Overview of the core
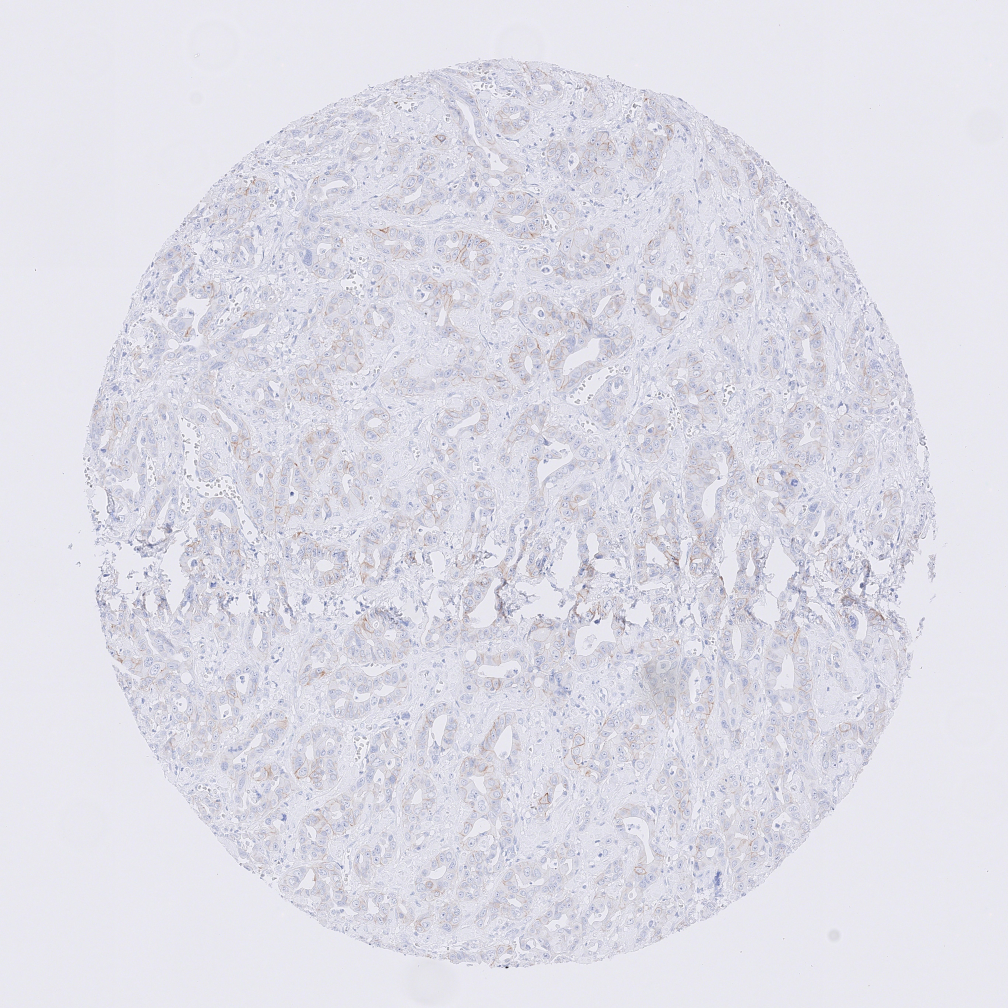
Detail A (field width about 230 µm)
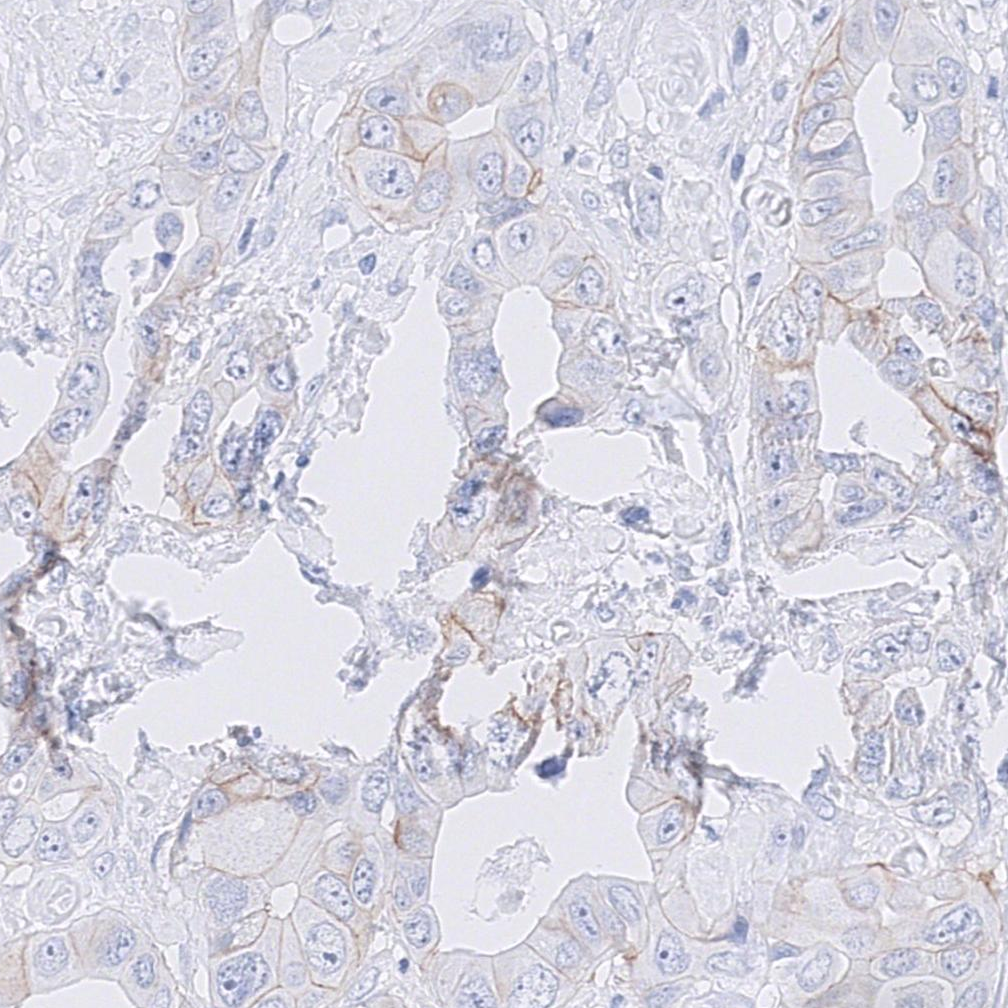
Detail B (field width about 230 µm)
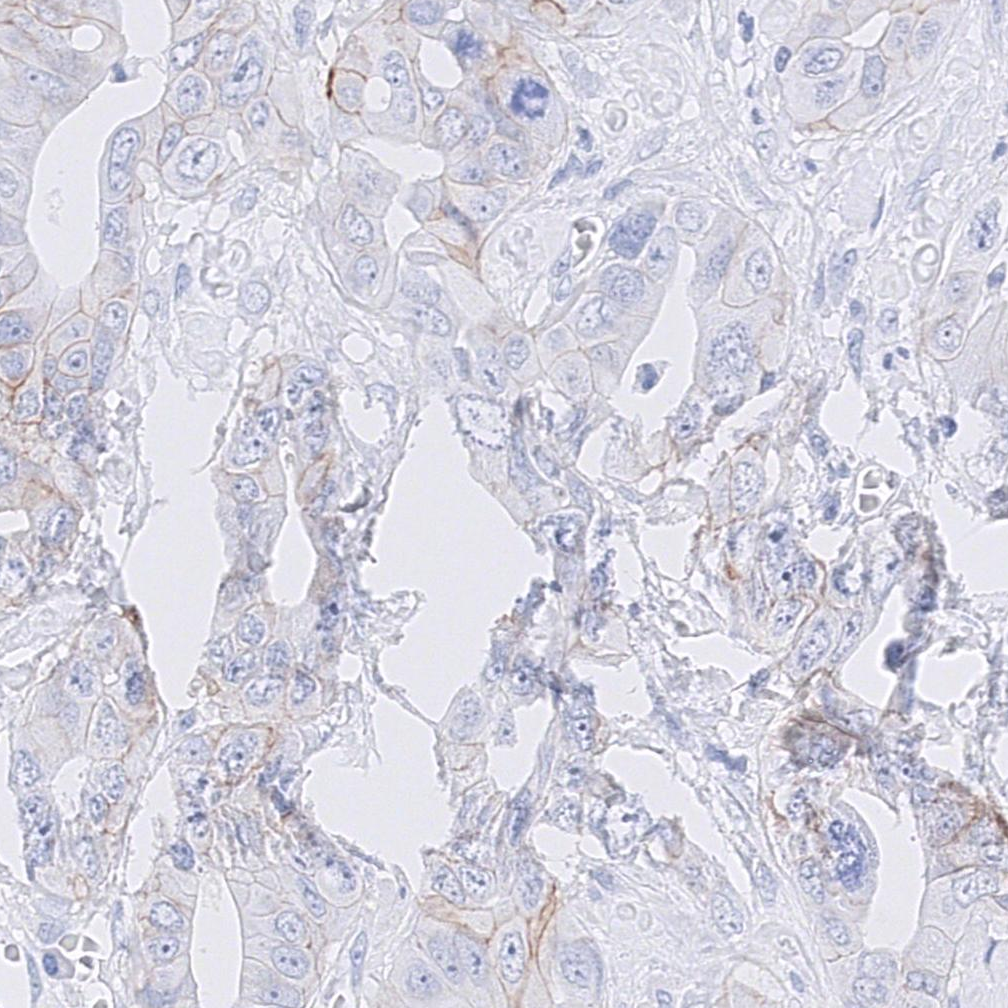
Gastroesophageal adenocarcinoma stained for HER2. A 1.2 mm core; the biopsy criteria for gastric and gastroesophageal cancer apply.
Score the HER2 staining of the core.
HER2 score: 2+ (equivocal).
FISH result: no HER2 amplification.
The final HER2 status is negative.